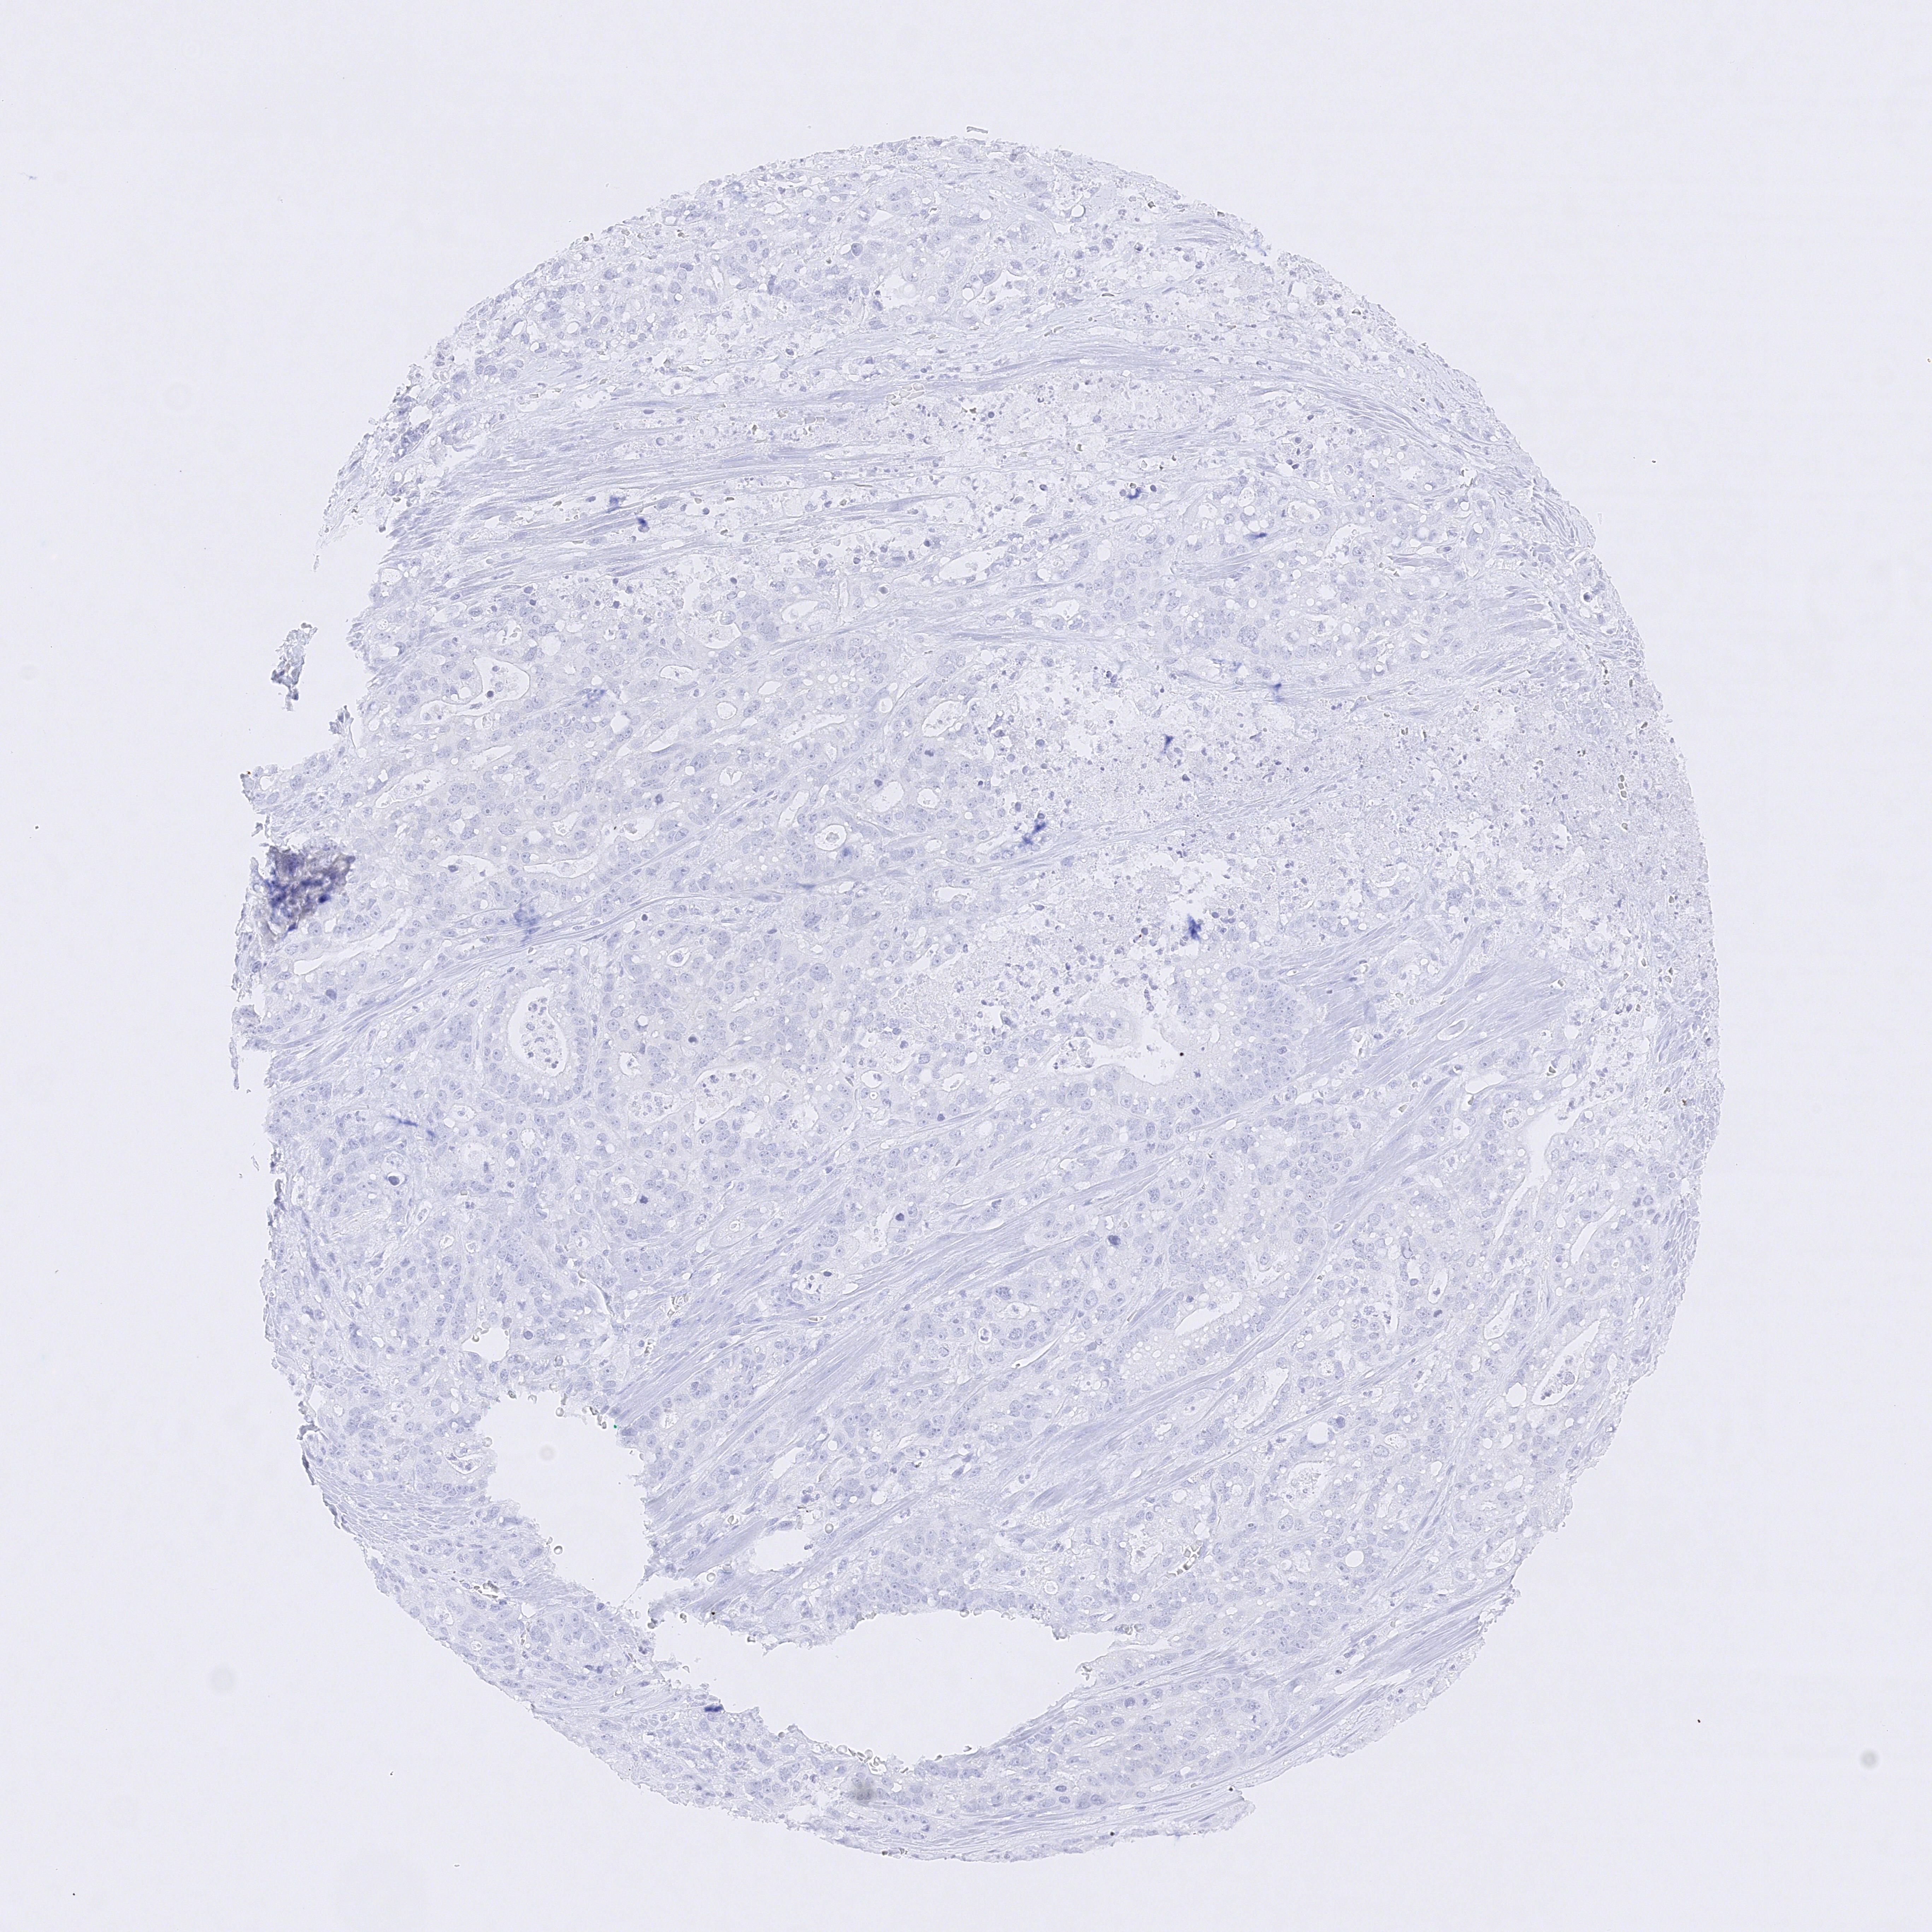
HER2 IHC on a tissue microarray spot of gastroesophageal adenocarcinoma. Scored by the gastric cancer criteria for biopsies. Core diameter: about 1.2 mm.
HER2 score: 0
Interpretation: negative